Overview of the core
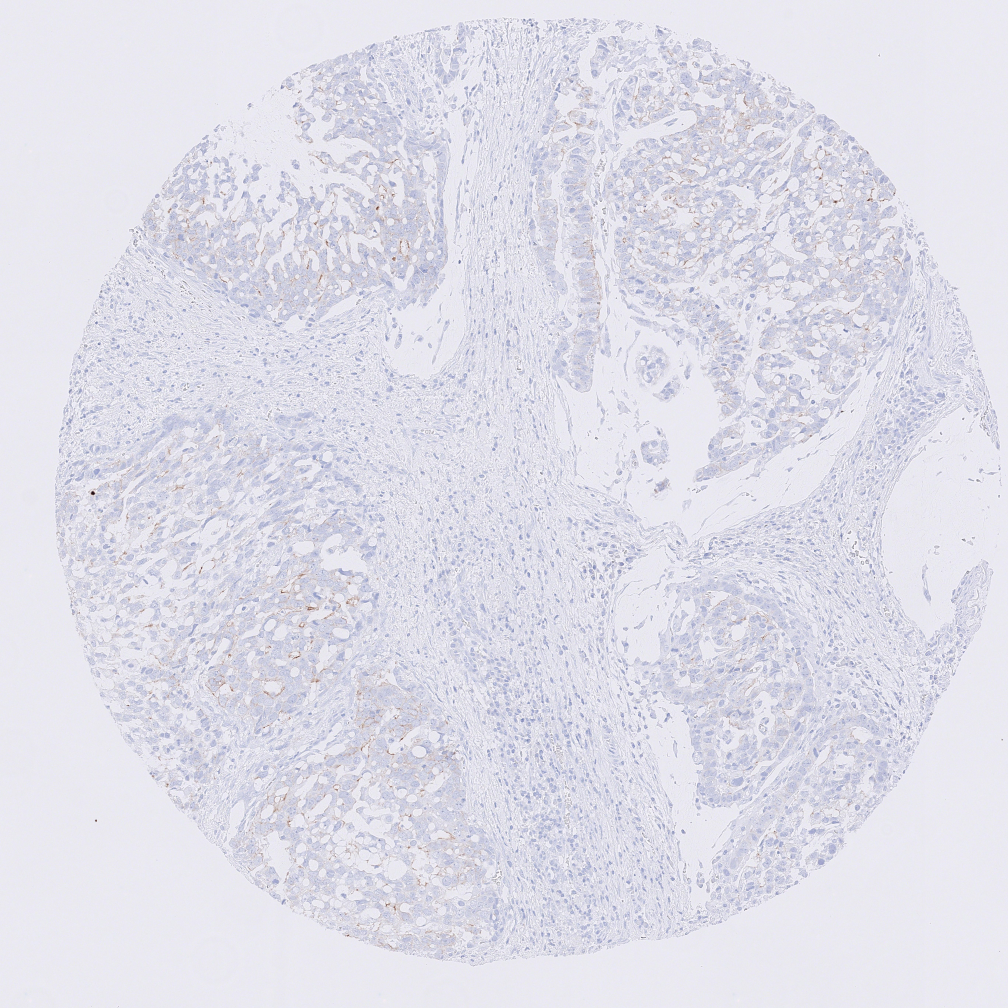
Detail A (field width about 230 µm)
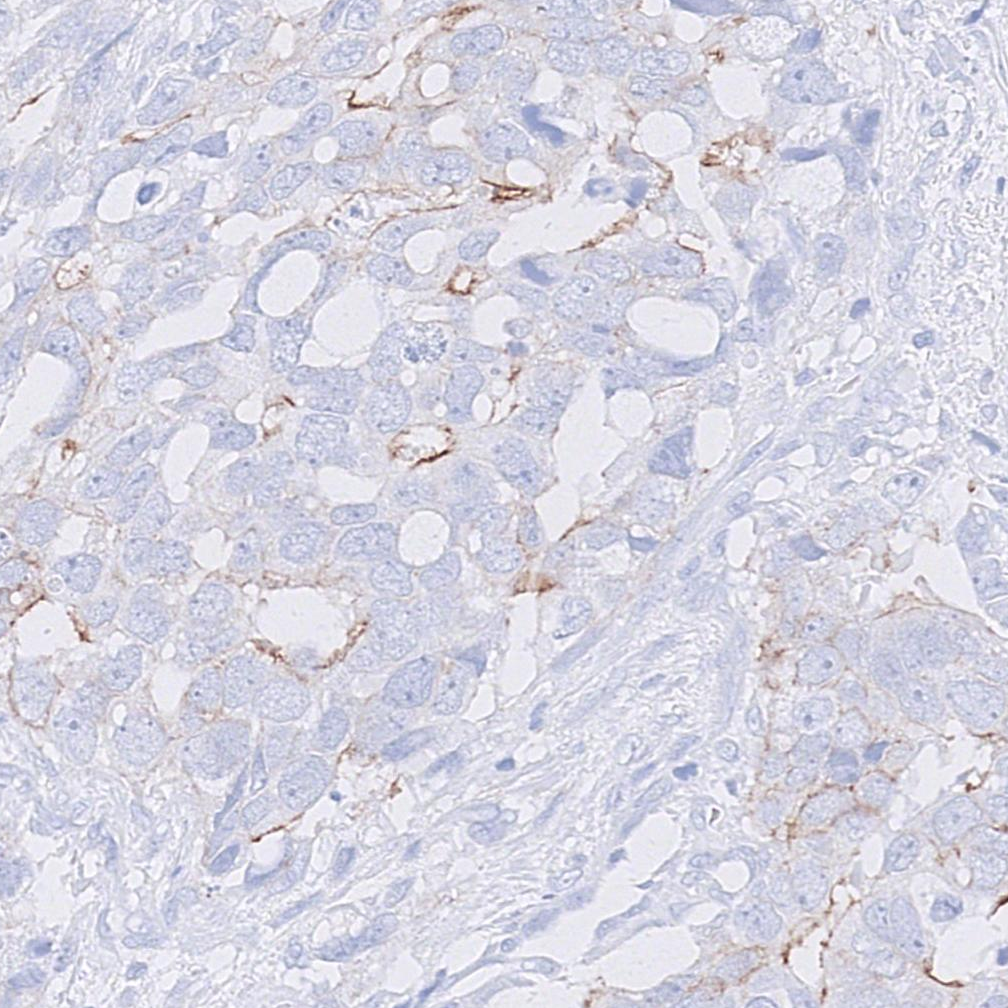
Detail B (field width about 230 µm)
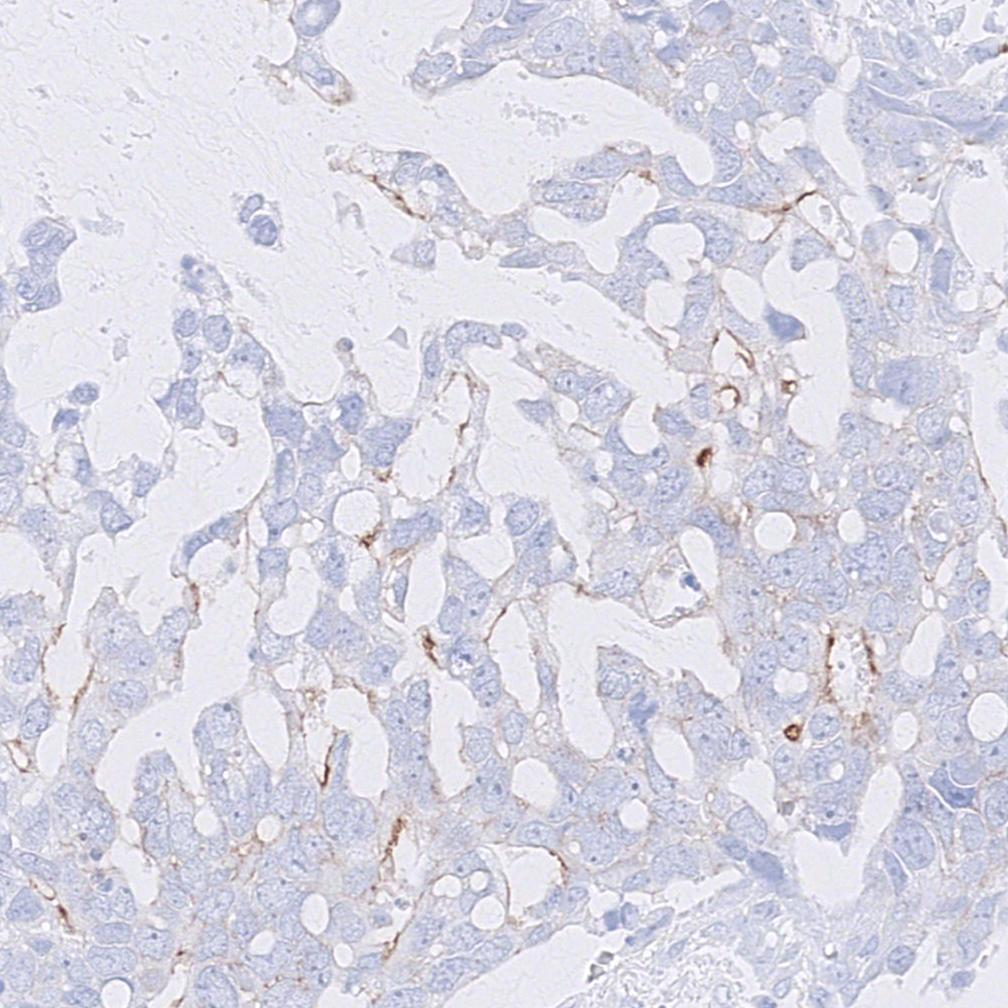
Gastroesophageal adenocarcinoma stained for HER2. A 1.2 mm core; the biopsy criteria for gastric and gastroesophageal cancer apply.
HER2 score: 1+
Interpretation: negative